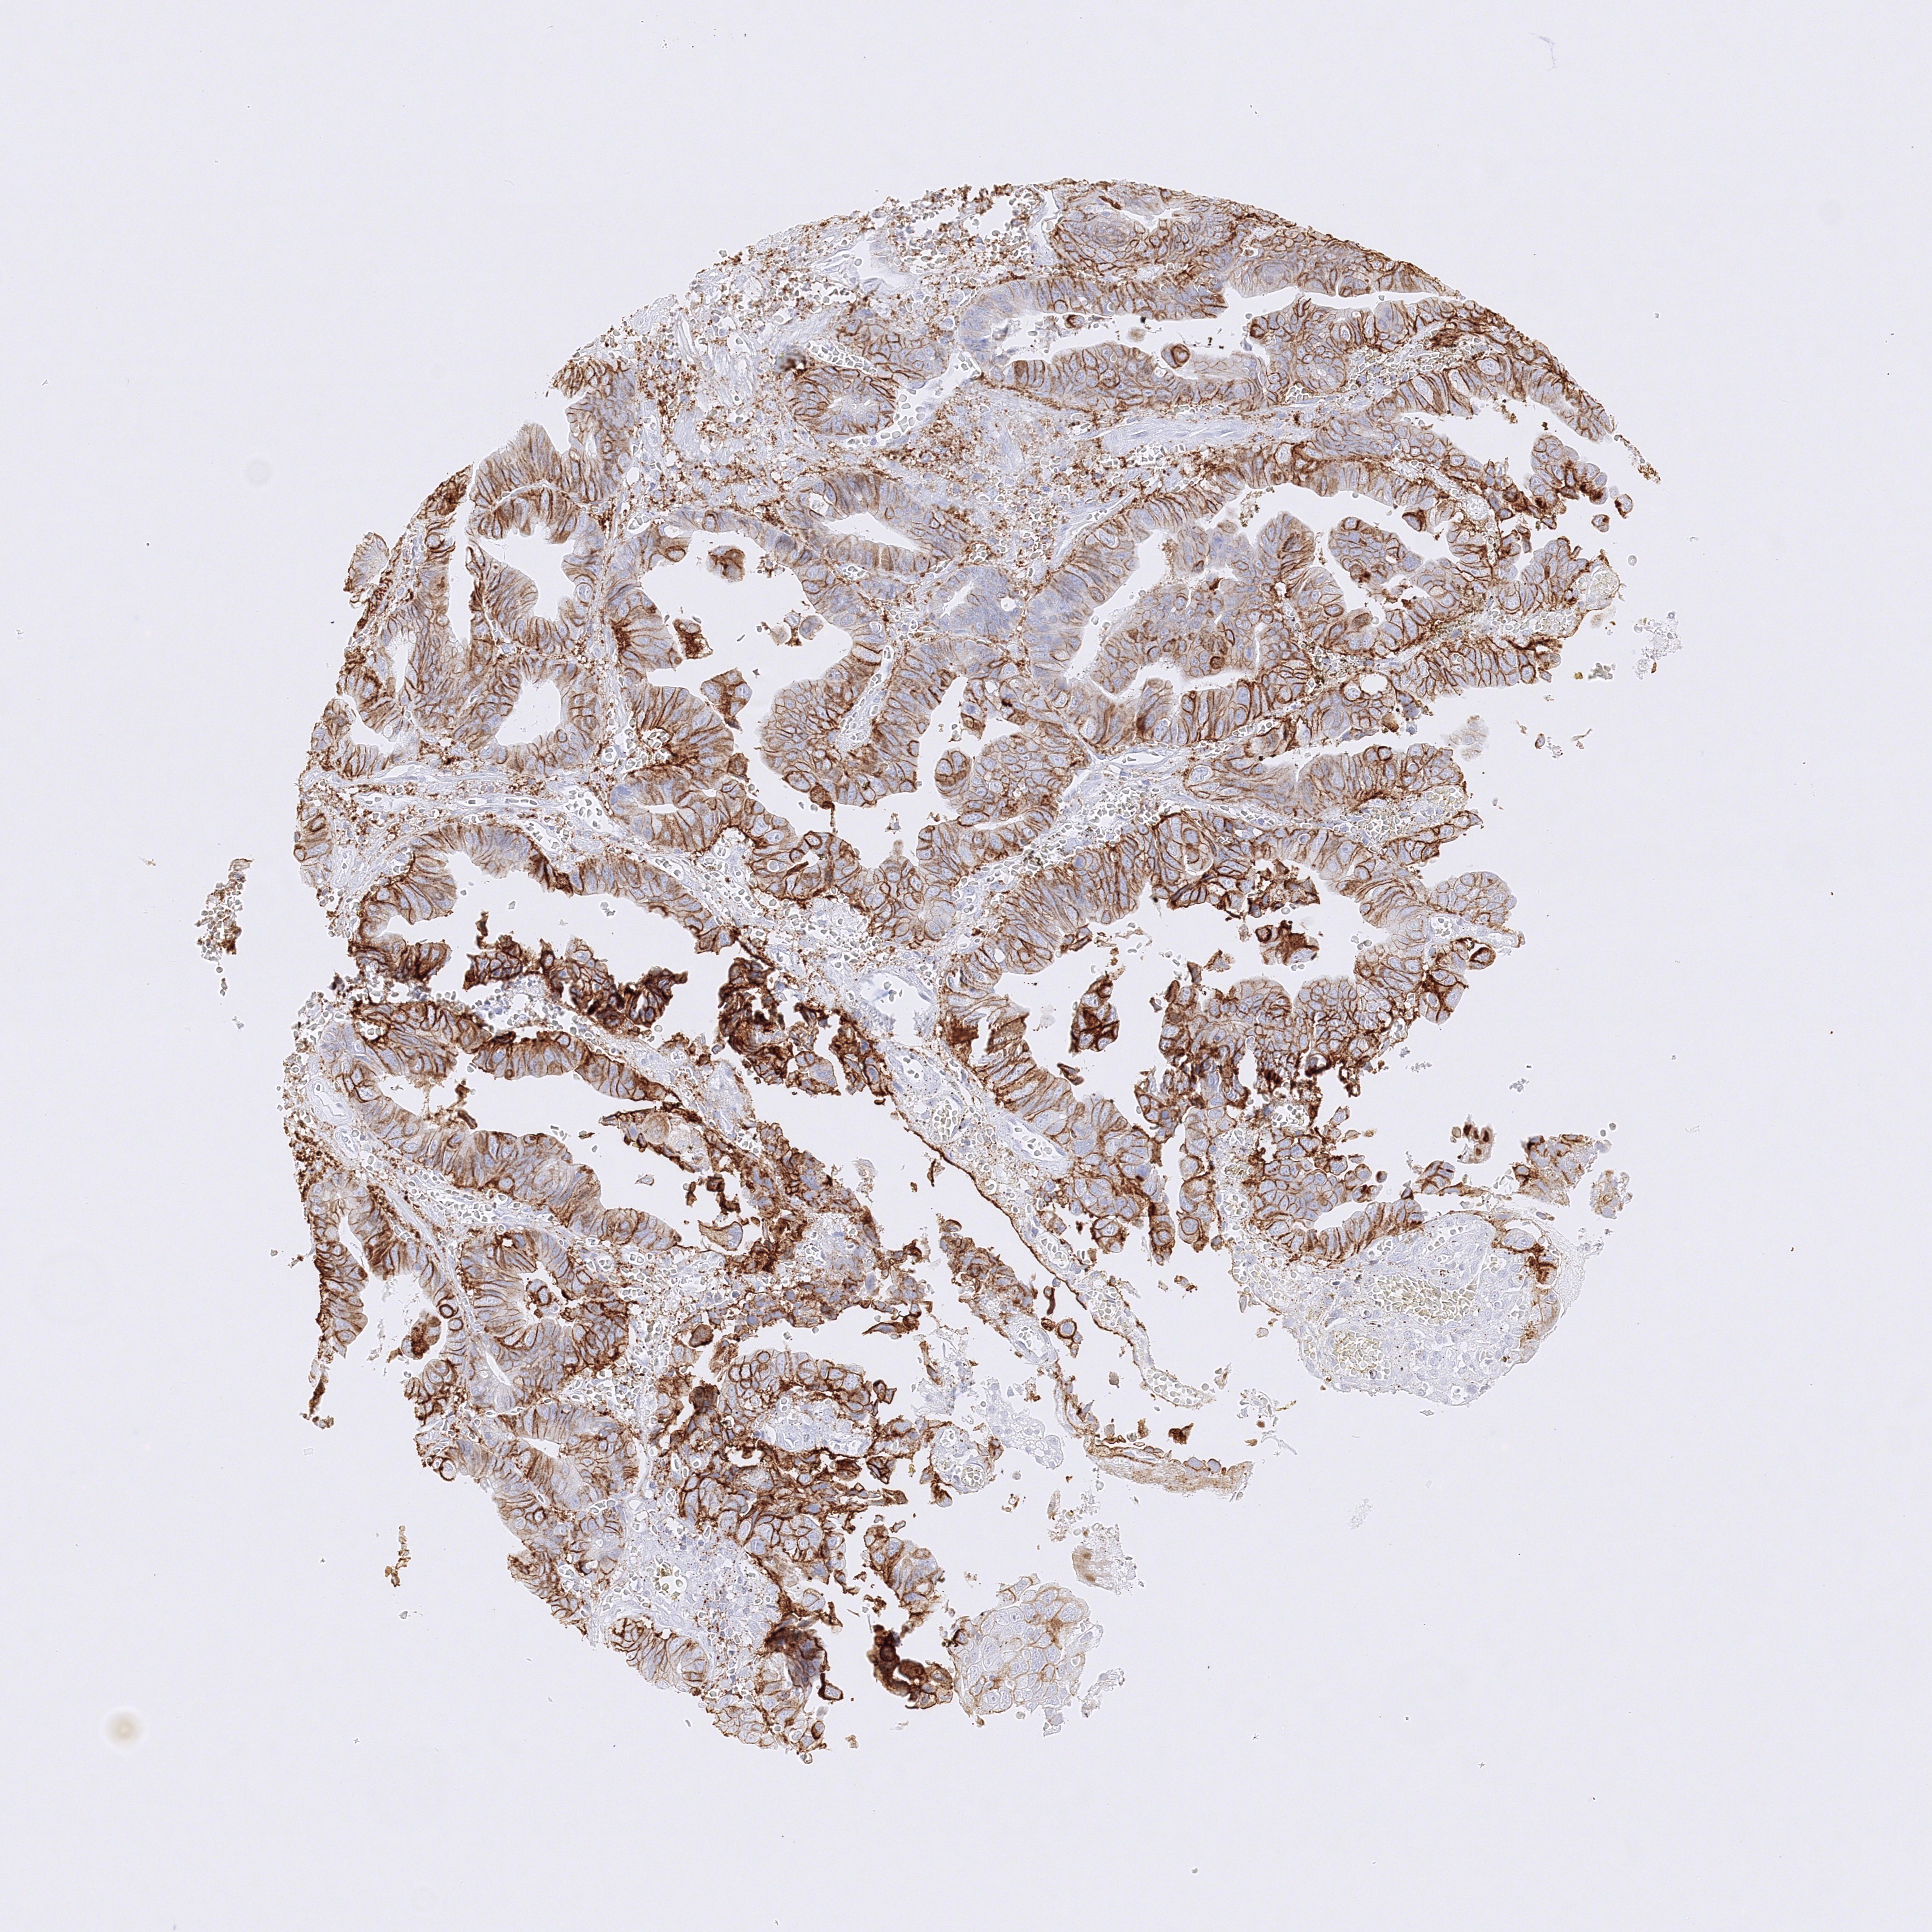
Gastroesophageal adenocarcinoma stained for HER2.
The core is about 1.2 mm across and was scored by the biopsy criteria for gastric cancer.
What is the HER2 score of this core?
Score 3+, which is positive.